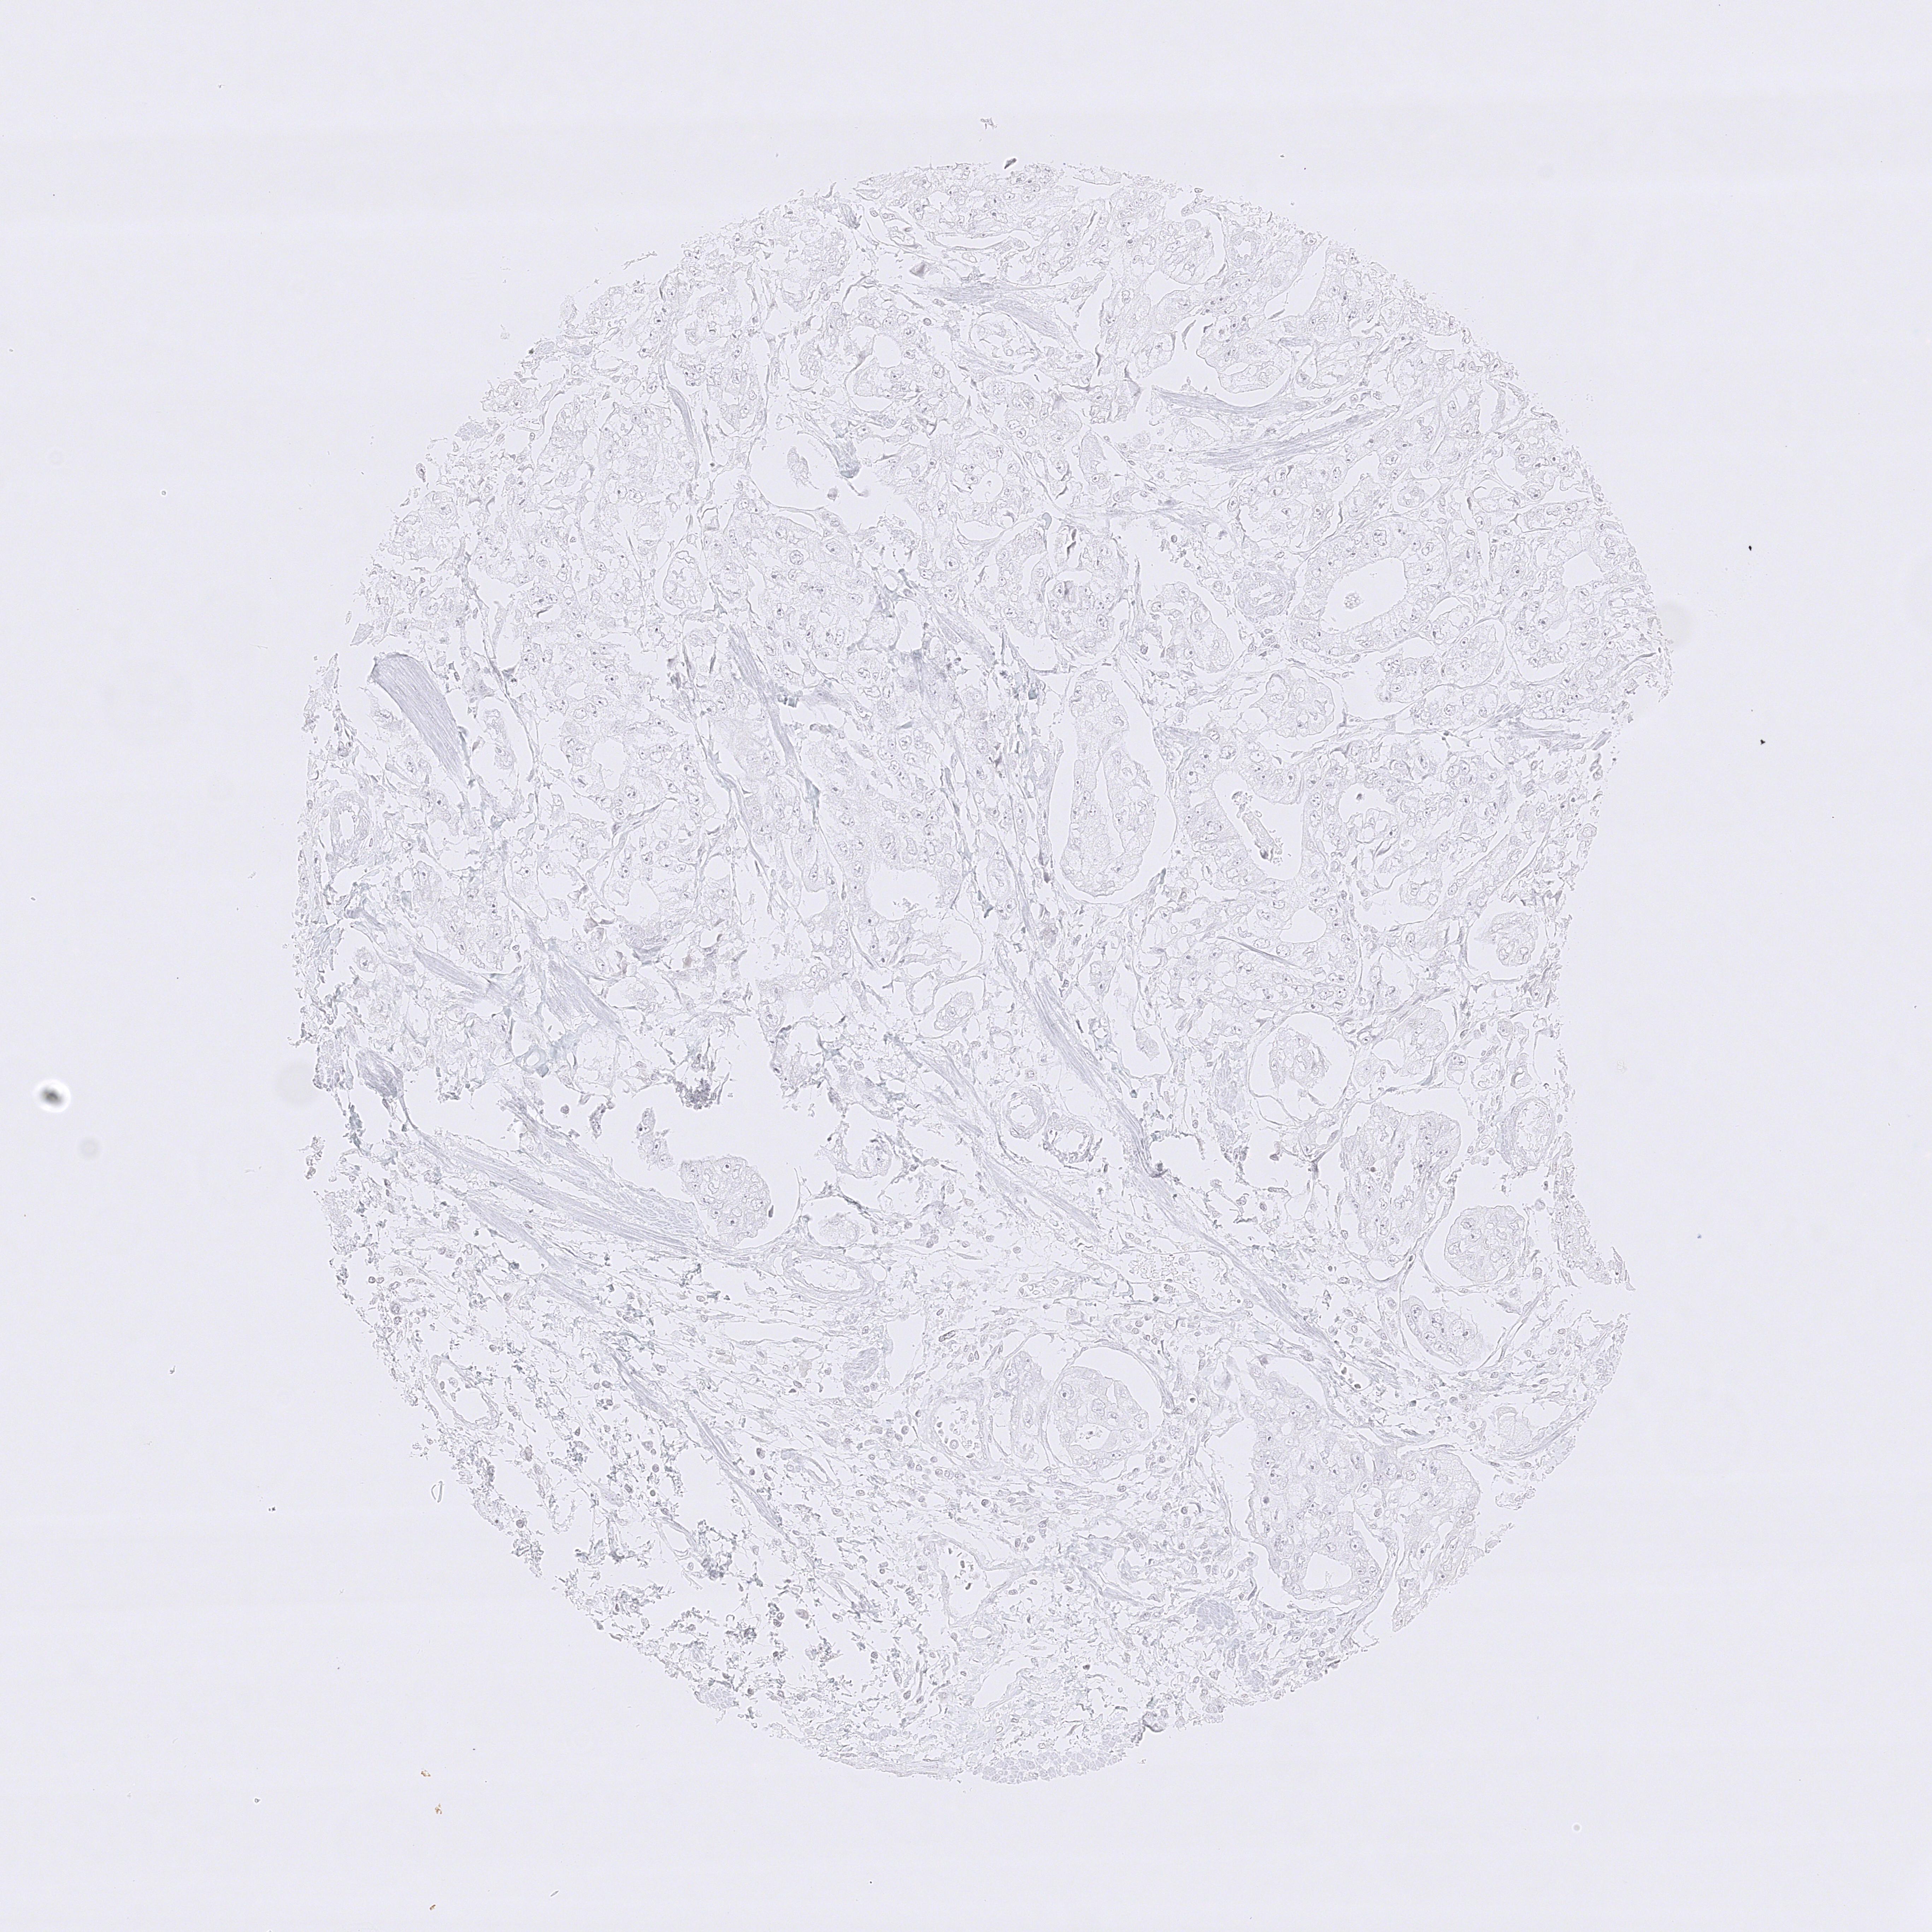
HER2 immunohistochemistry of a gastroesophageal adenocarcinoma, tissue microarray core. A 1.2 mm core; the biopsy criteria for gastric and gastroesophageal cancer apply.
IHC score: 0 (negative).